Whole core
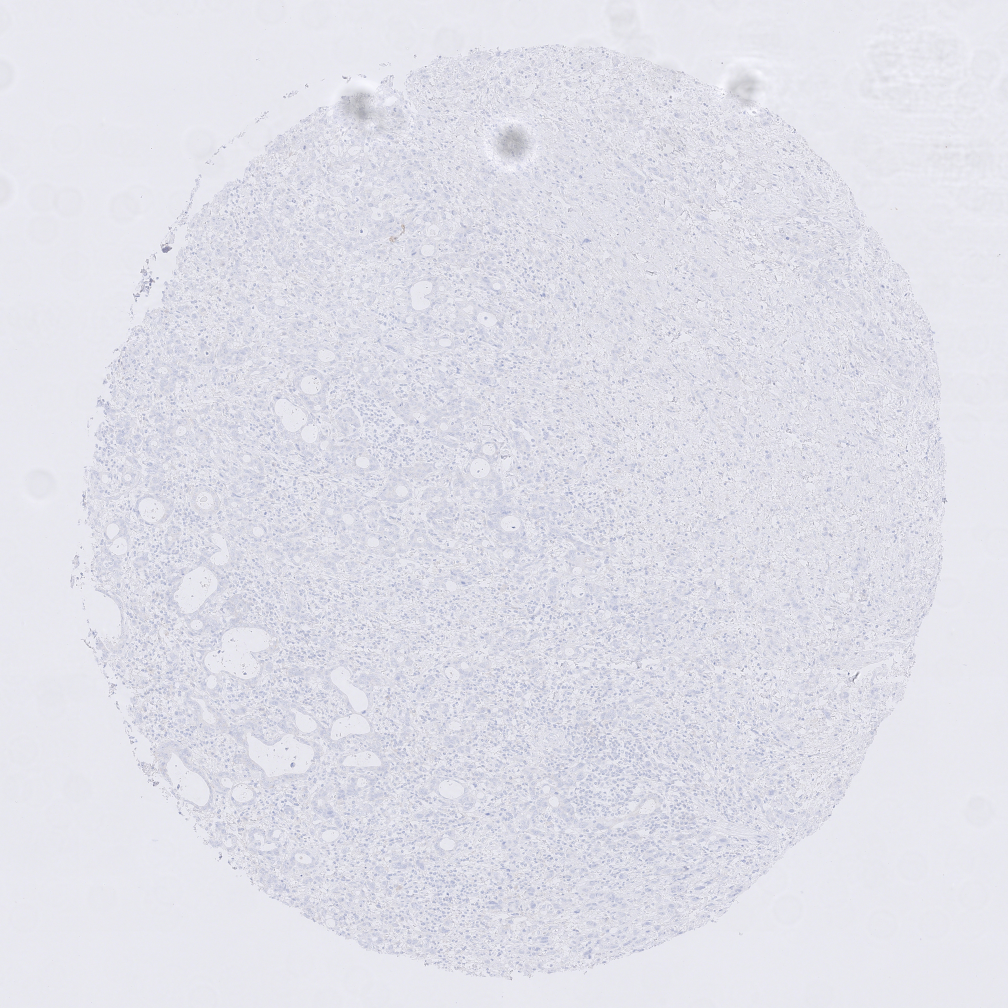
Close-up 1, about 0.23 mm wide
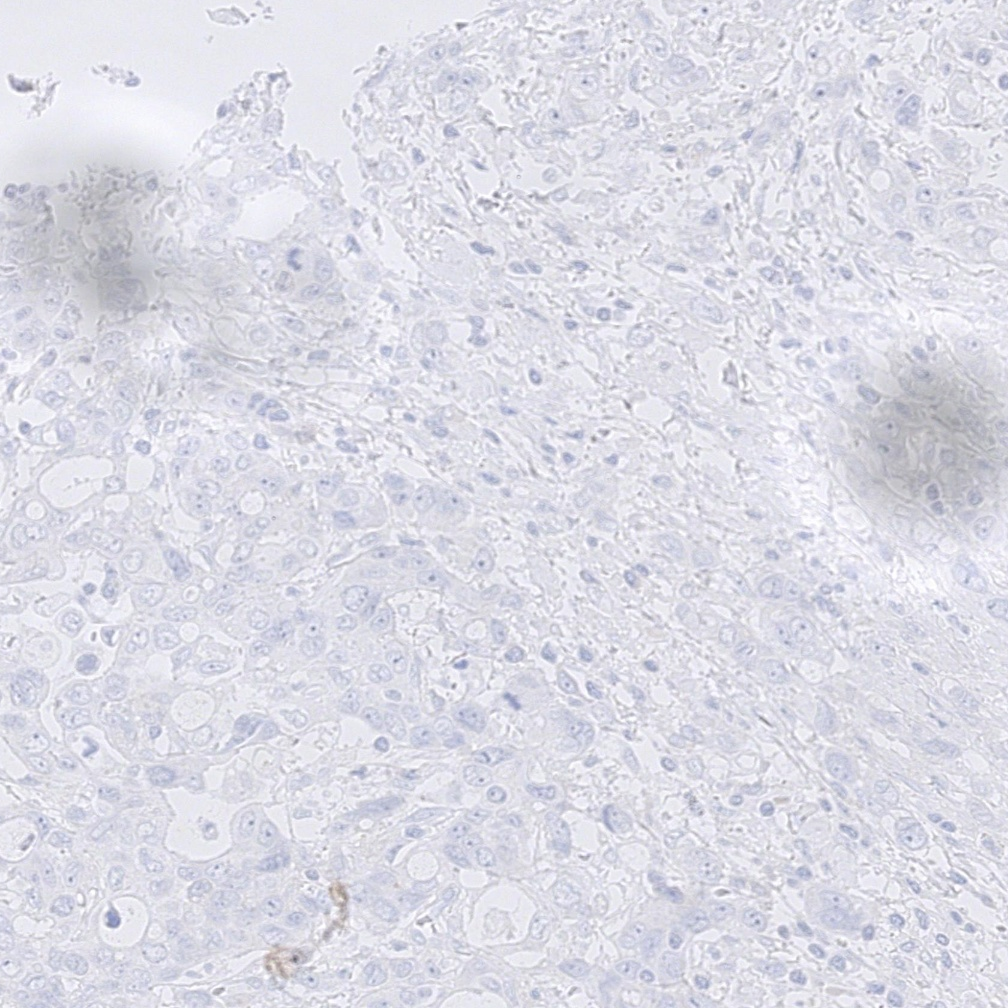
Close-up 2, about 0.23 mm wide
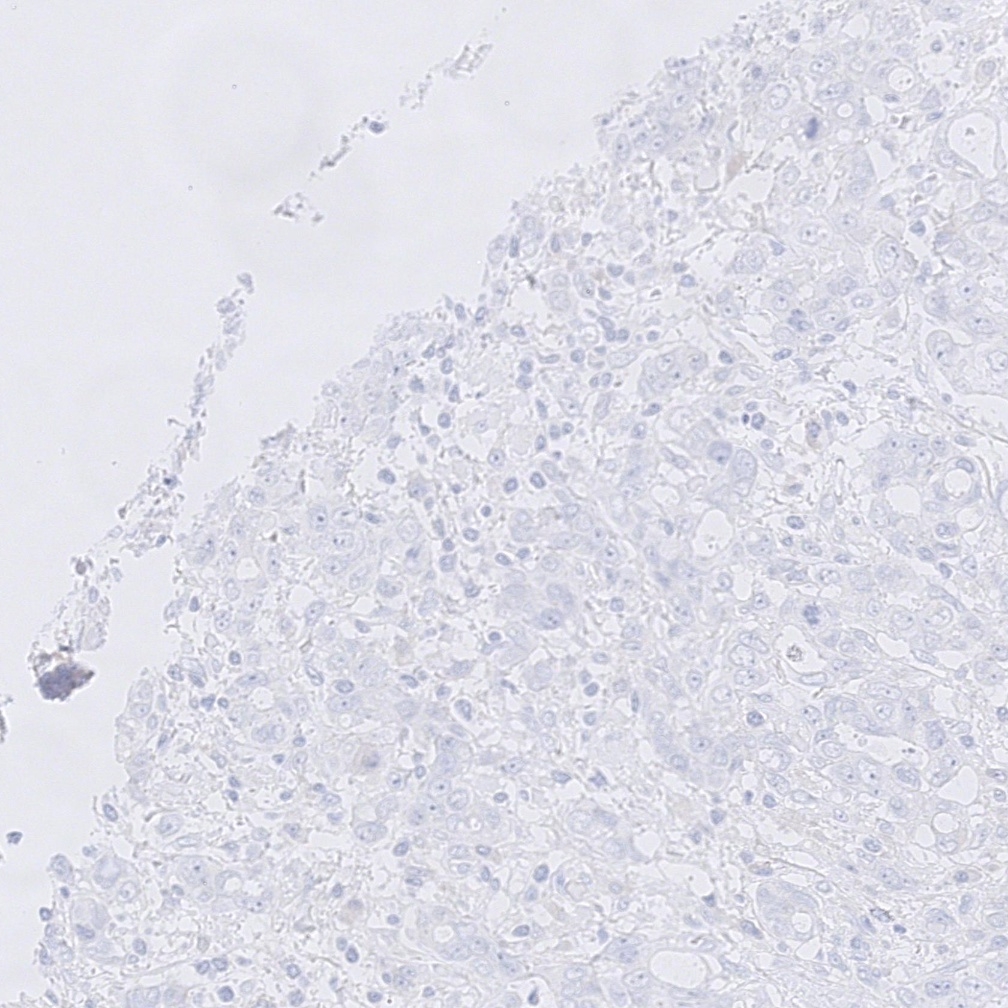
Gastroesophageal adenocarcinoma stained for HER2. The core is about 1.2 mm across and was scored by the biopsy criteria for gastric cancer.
HER2 status: negative.